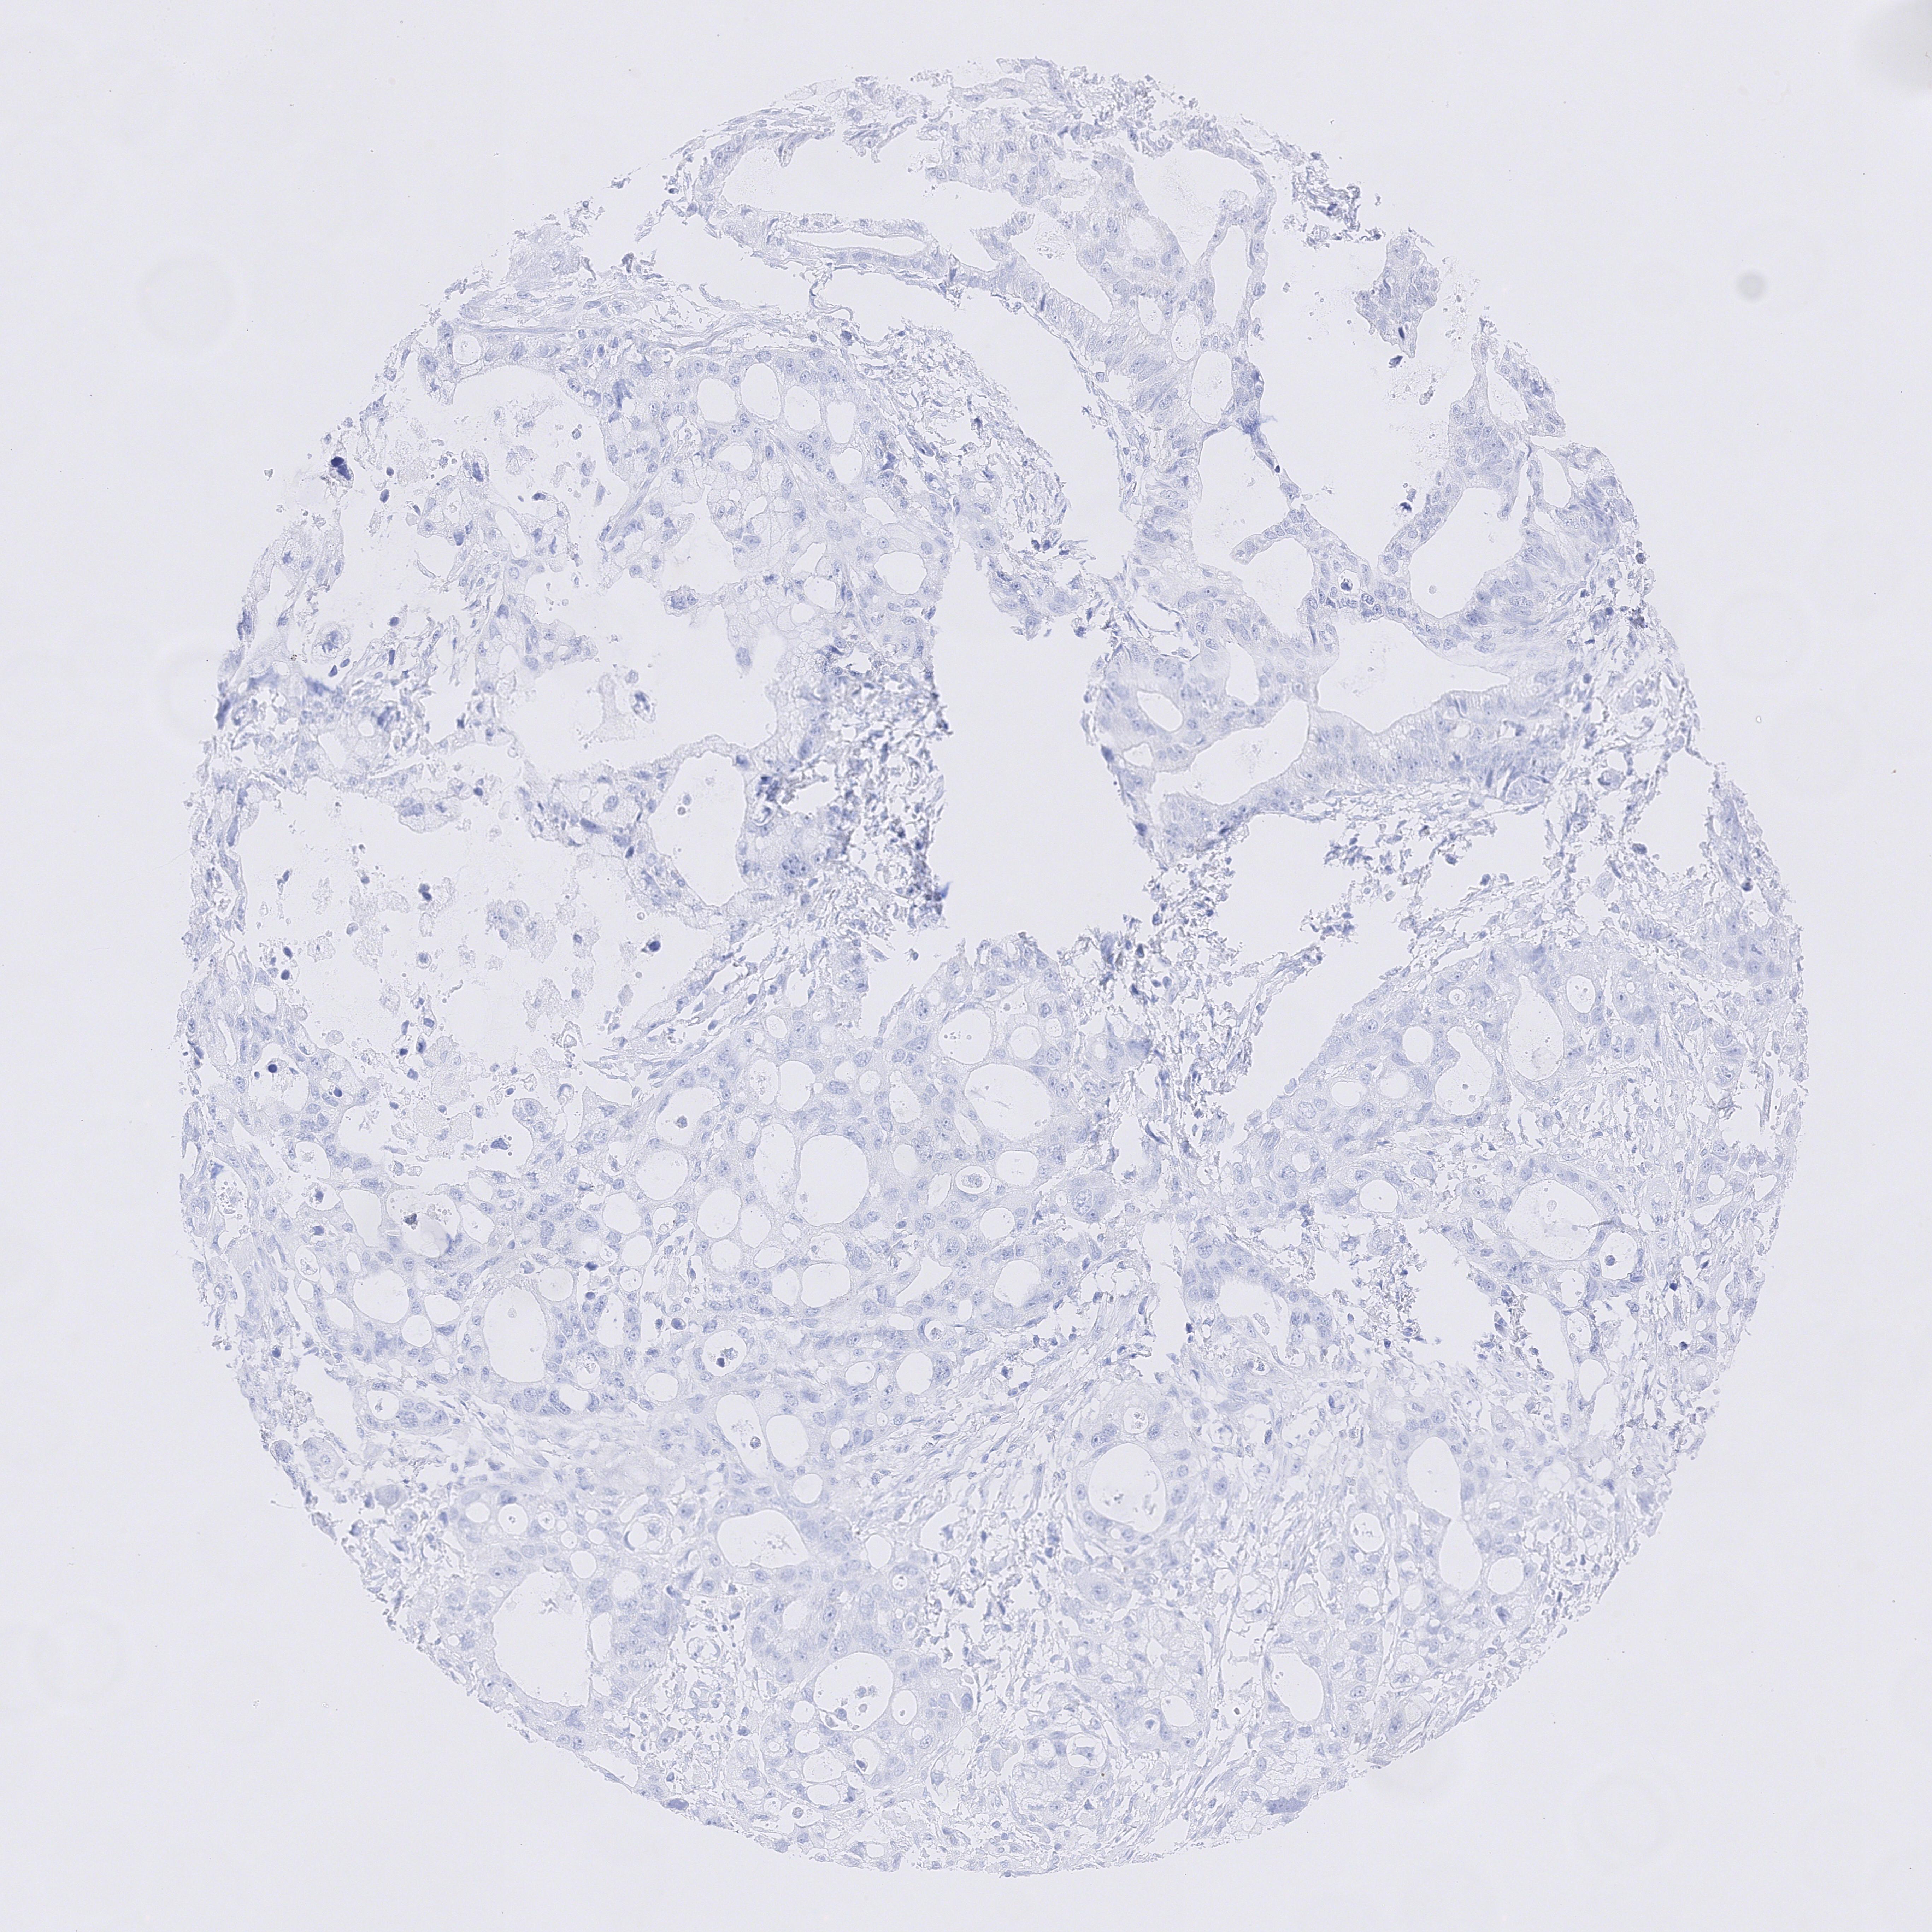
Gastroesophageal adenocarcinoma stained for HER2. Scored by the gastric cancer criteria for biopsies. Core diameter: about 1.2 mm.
{"her2_score": "0", "interpretation": "negative"}